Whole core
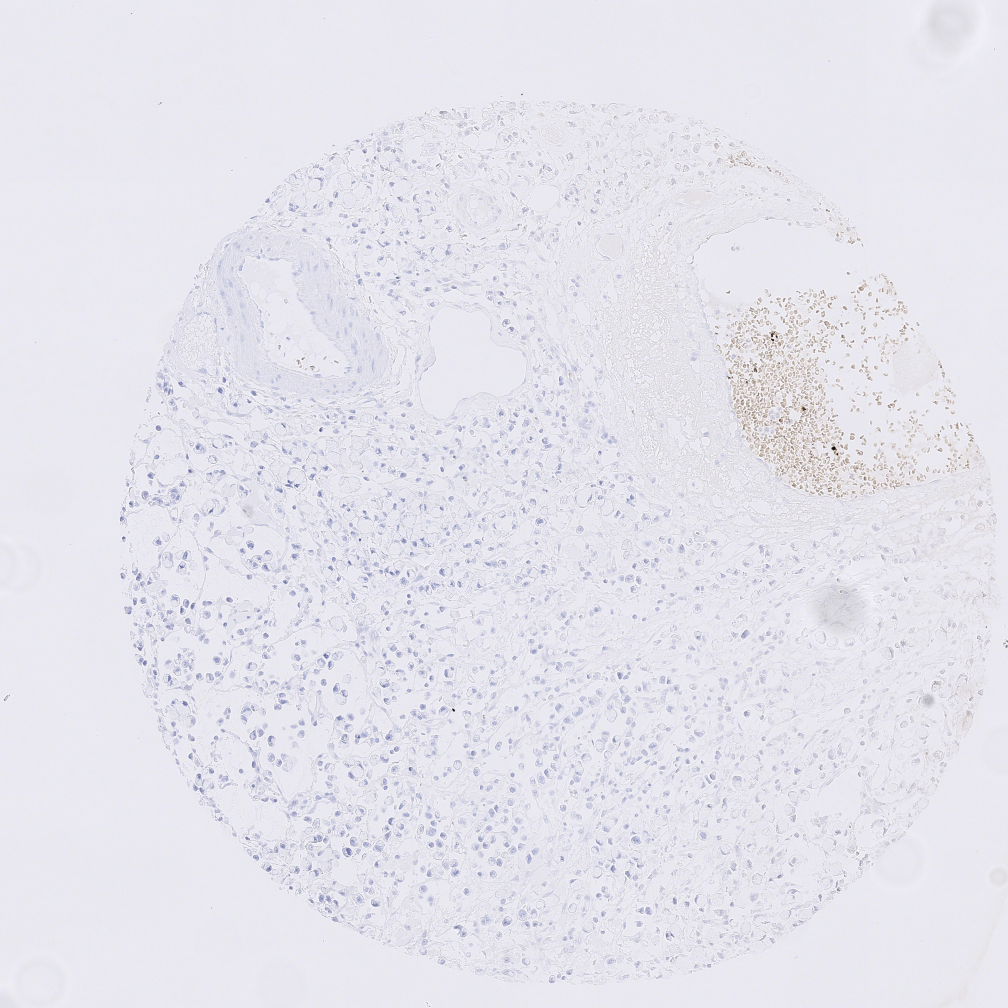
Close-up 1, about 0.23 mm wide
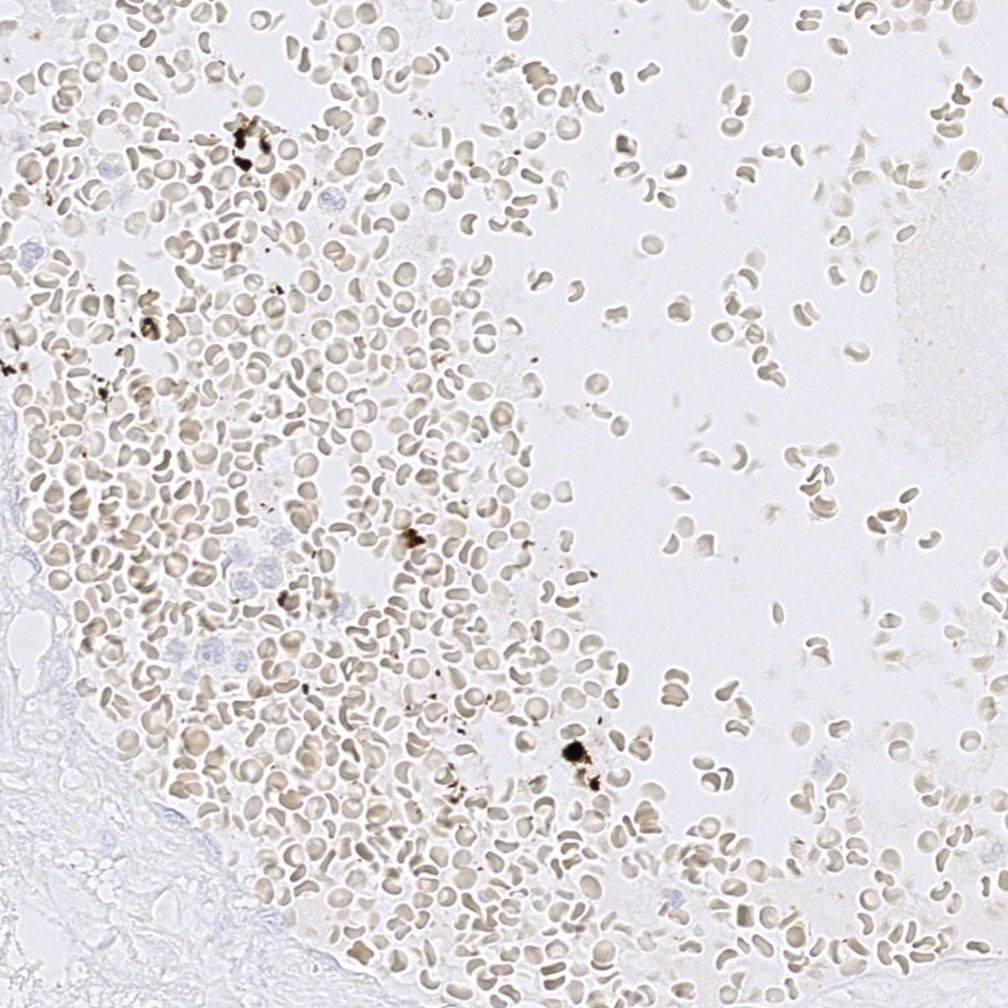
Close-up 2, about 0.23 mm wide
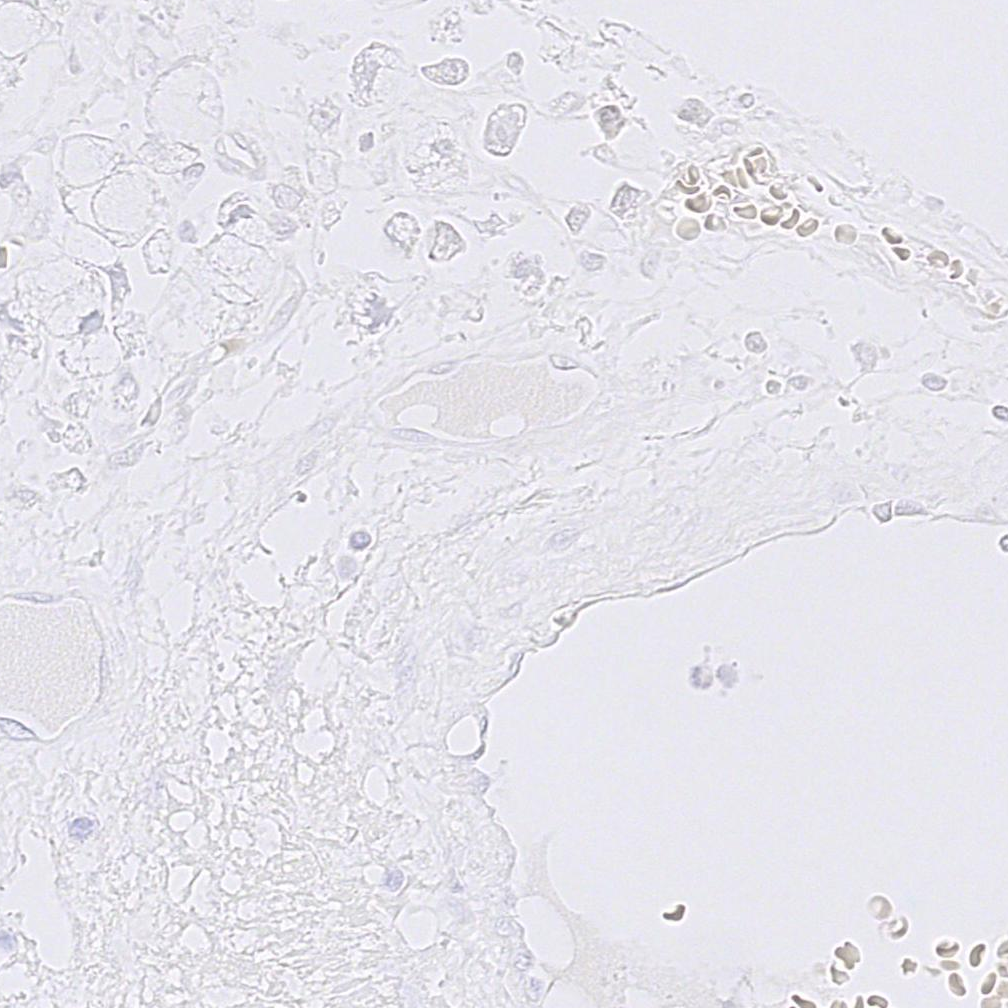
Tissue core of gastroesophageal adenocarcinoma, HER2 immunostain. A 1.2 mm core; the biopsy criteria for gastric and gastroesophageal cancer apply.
HER2 score: 0, negative. This score means no group of 5 or more tumor cells with membrane staining.